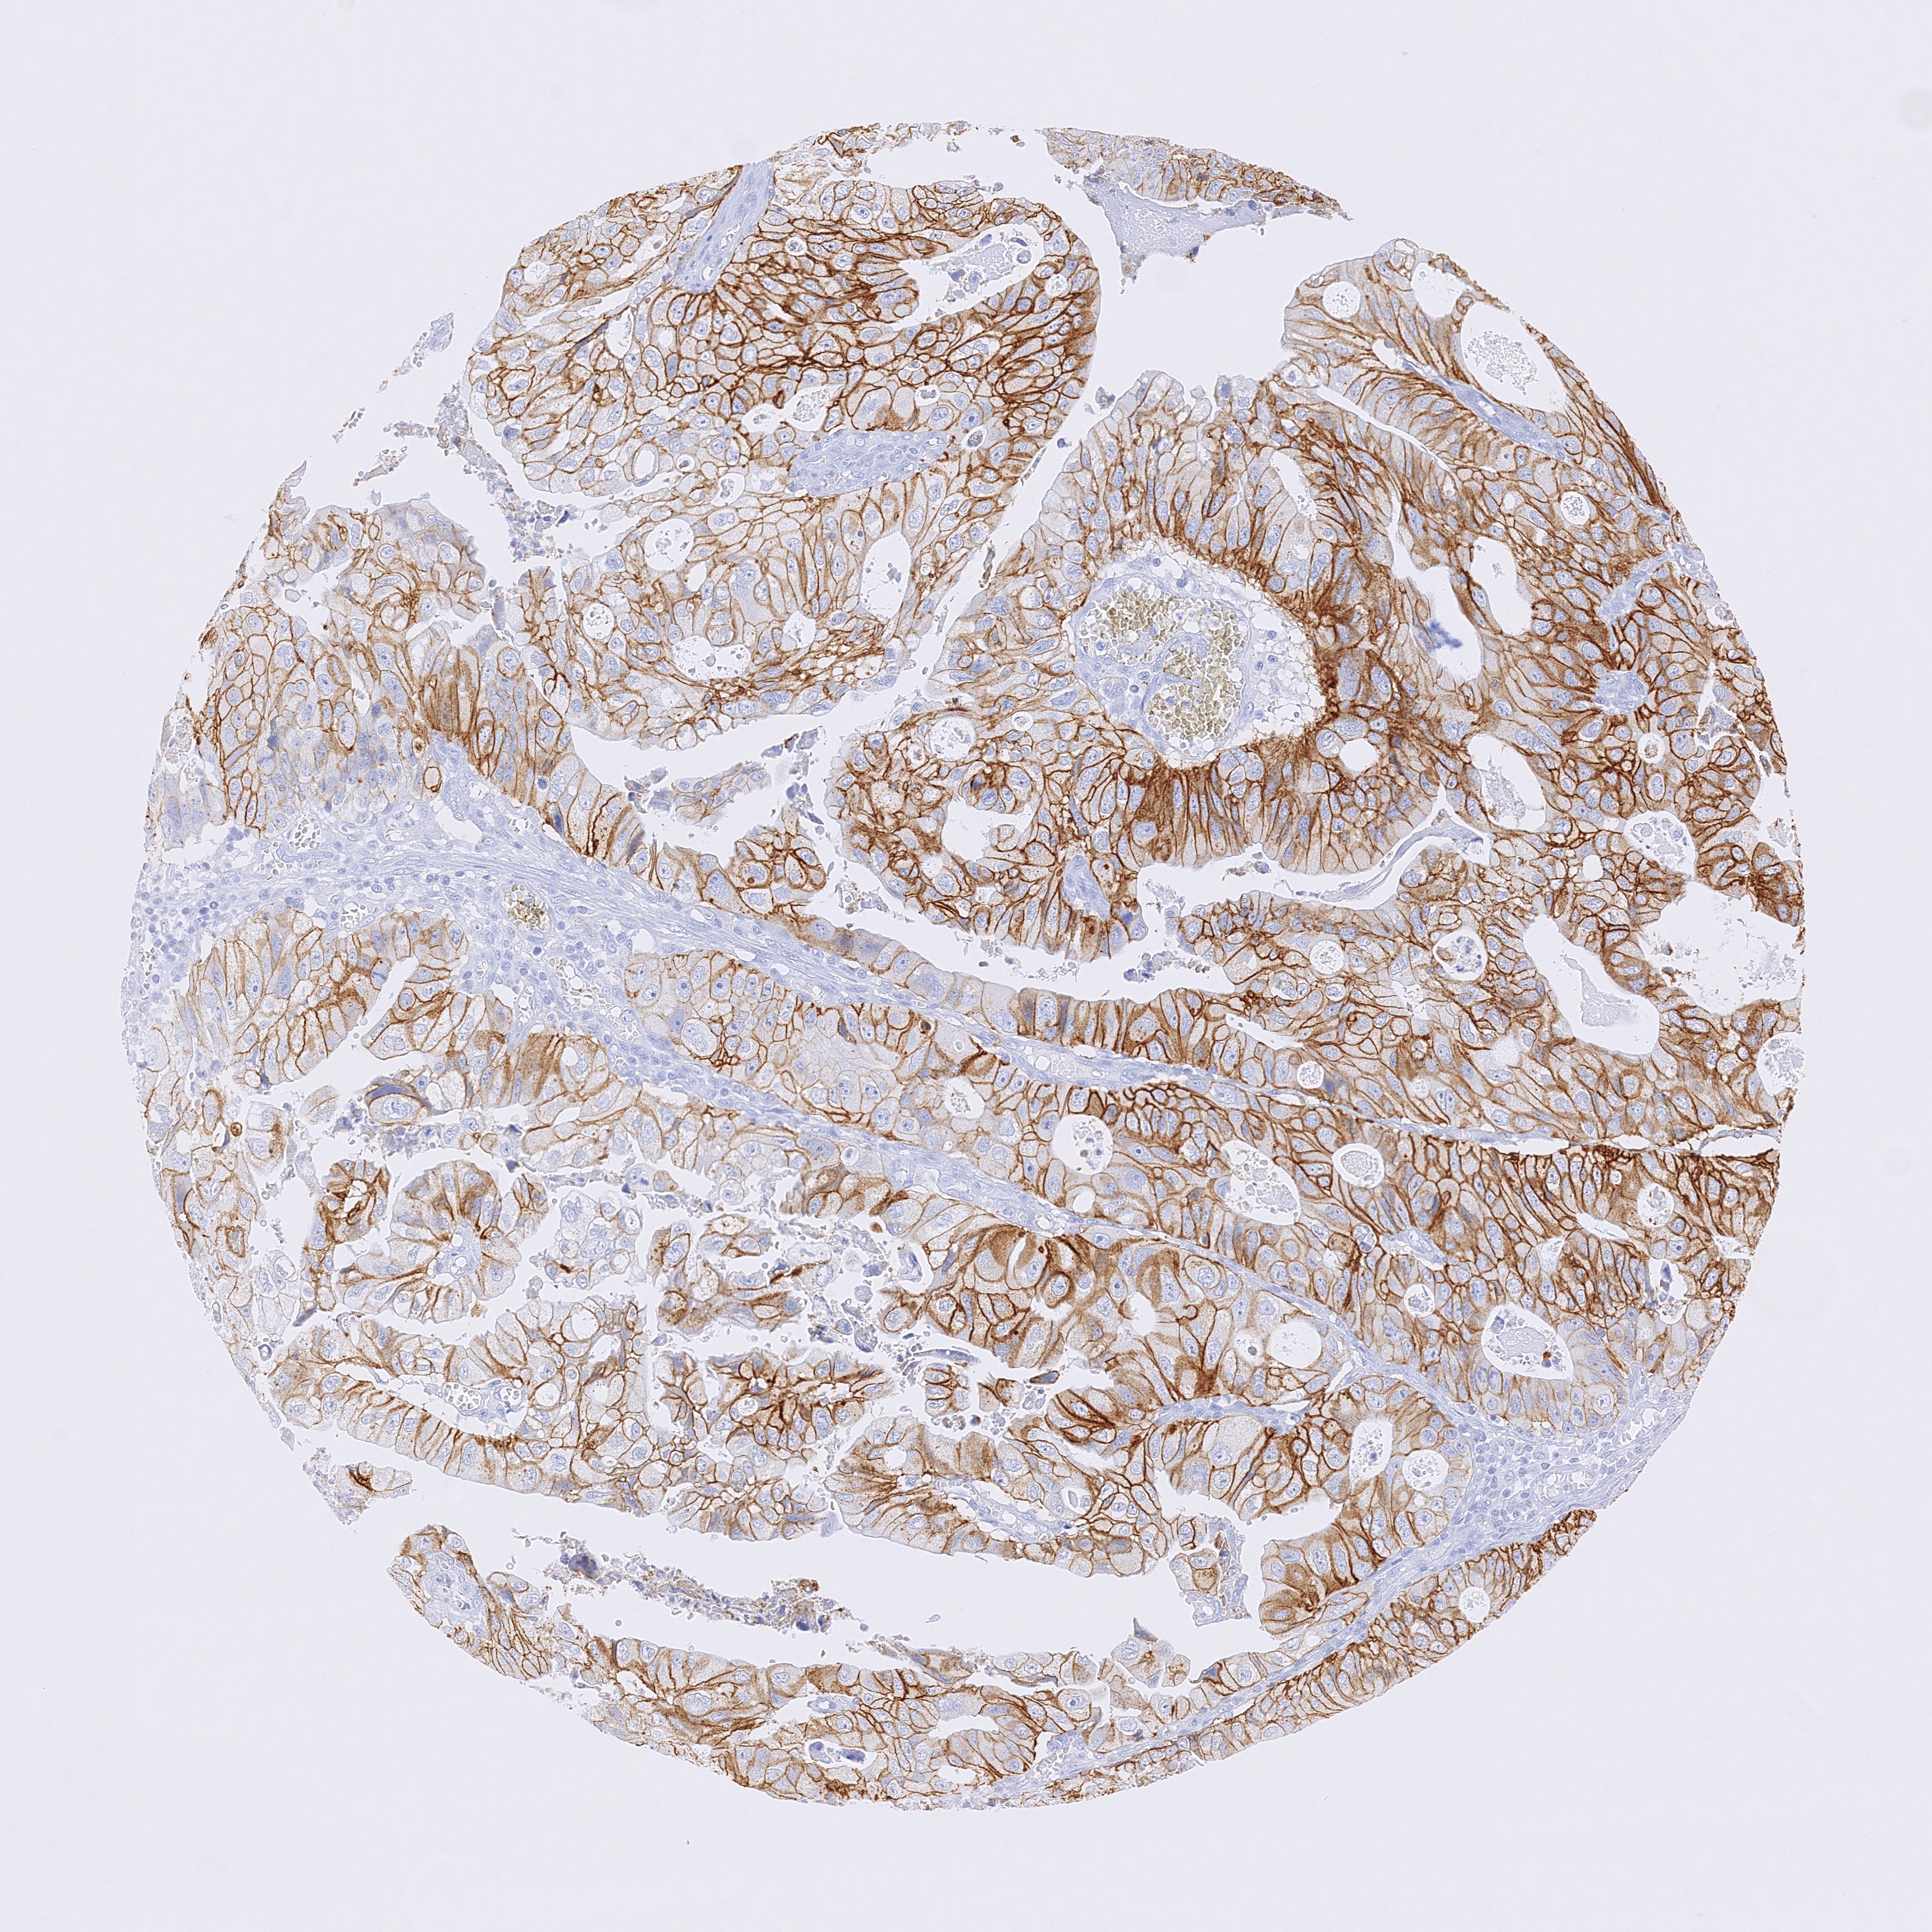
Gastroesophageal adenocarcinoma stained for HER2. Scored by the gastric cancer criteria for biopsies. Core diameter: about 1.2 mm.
Positive for HER2 by immunohistochemistry (score 3+).